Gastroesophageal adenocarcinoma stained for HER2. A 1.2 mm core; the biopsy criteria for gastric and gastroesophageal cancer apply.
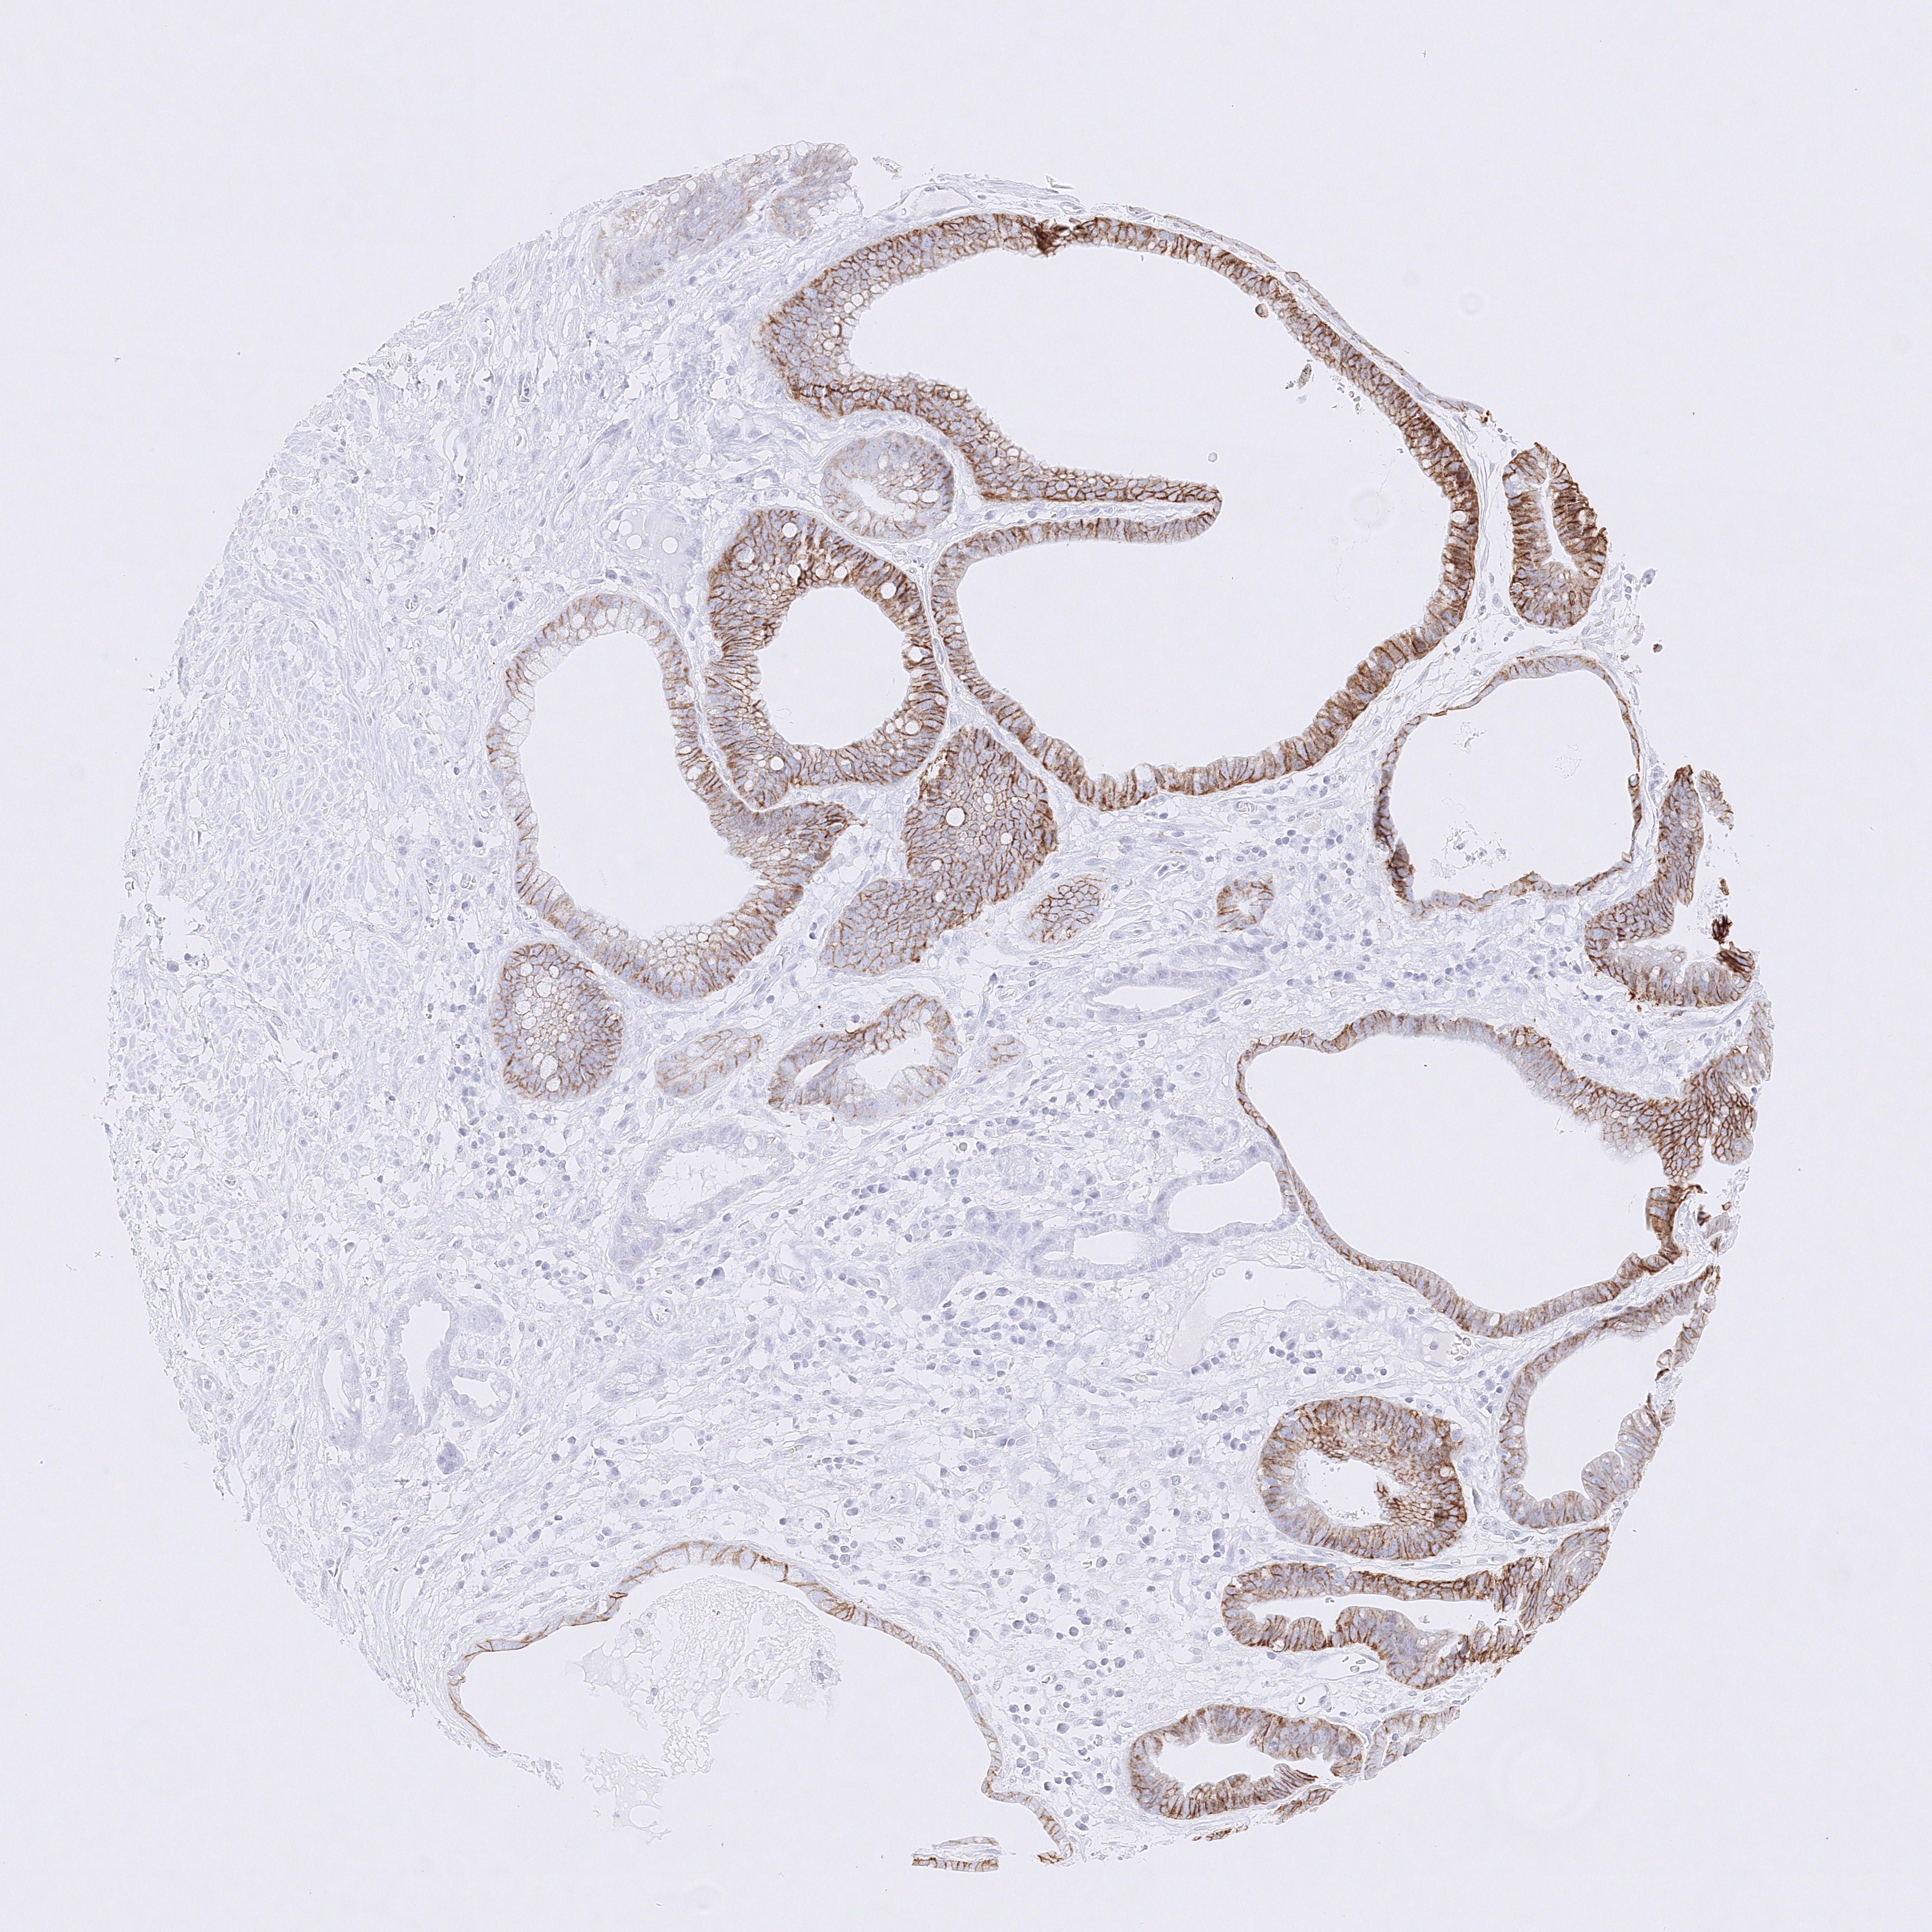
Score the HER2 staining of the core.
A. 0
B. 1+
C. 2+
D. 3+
D. 3+